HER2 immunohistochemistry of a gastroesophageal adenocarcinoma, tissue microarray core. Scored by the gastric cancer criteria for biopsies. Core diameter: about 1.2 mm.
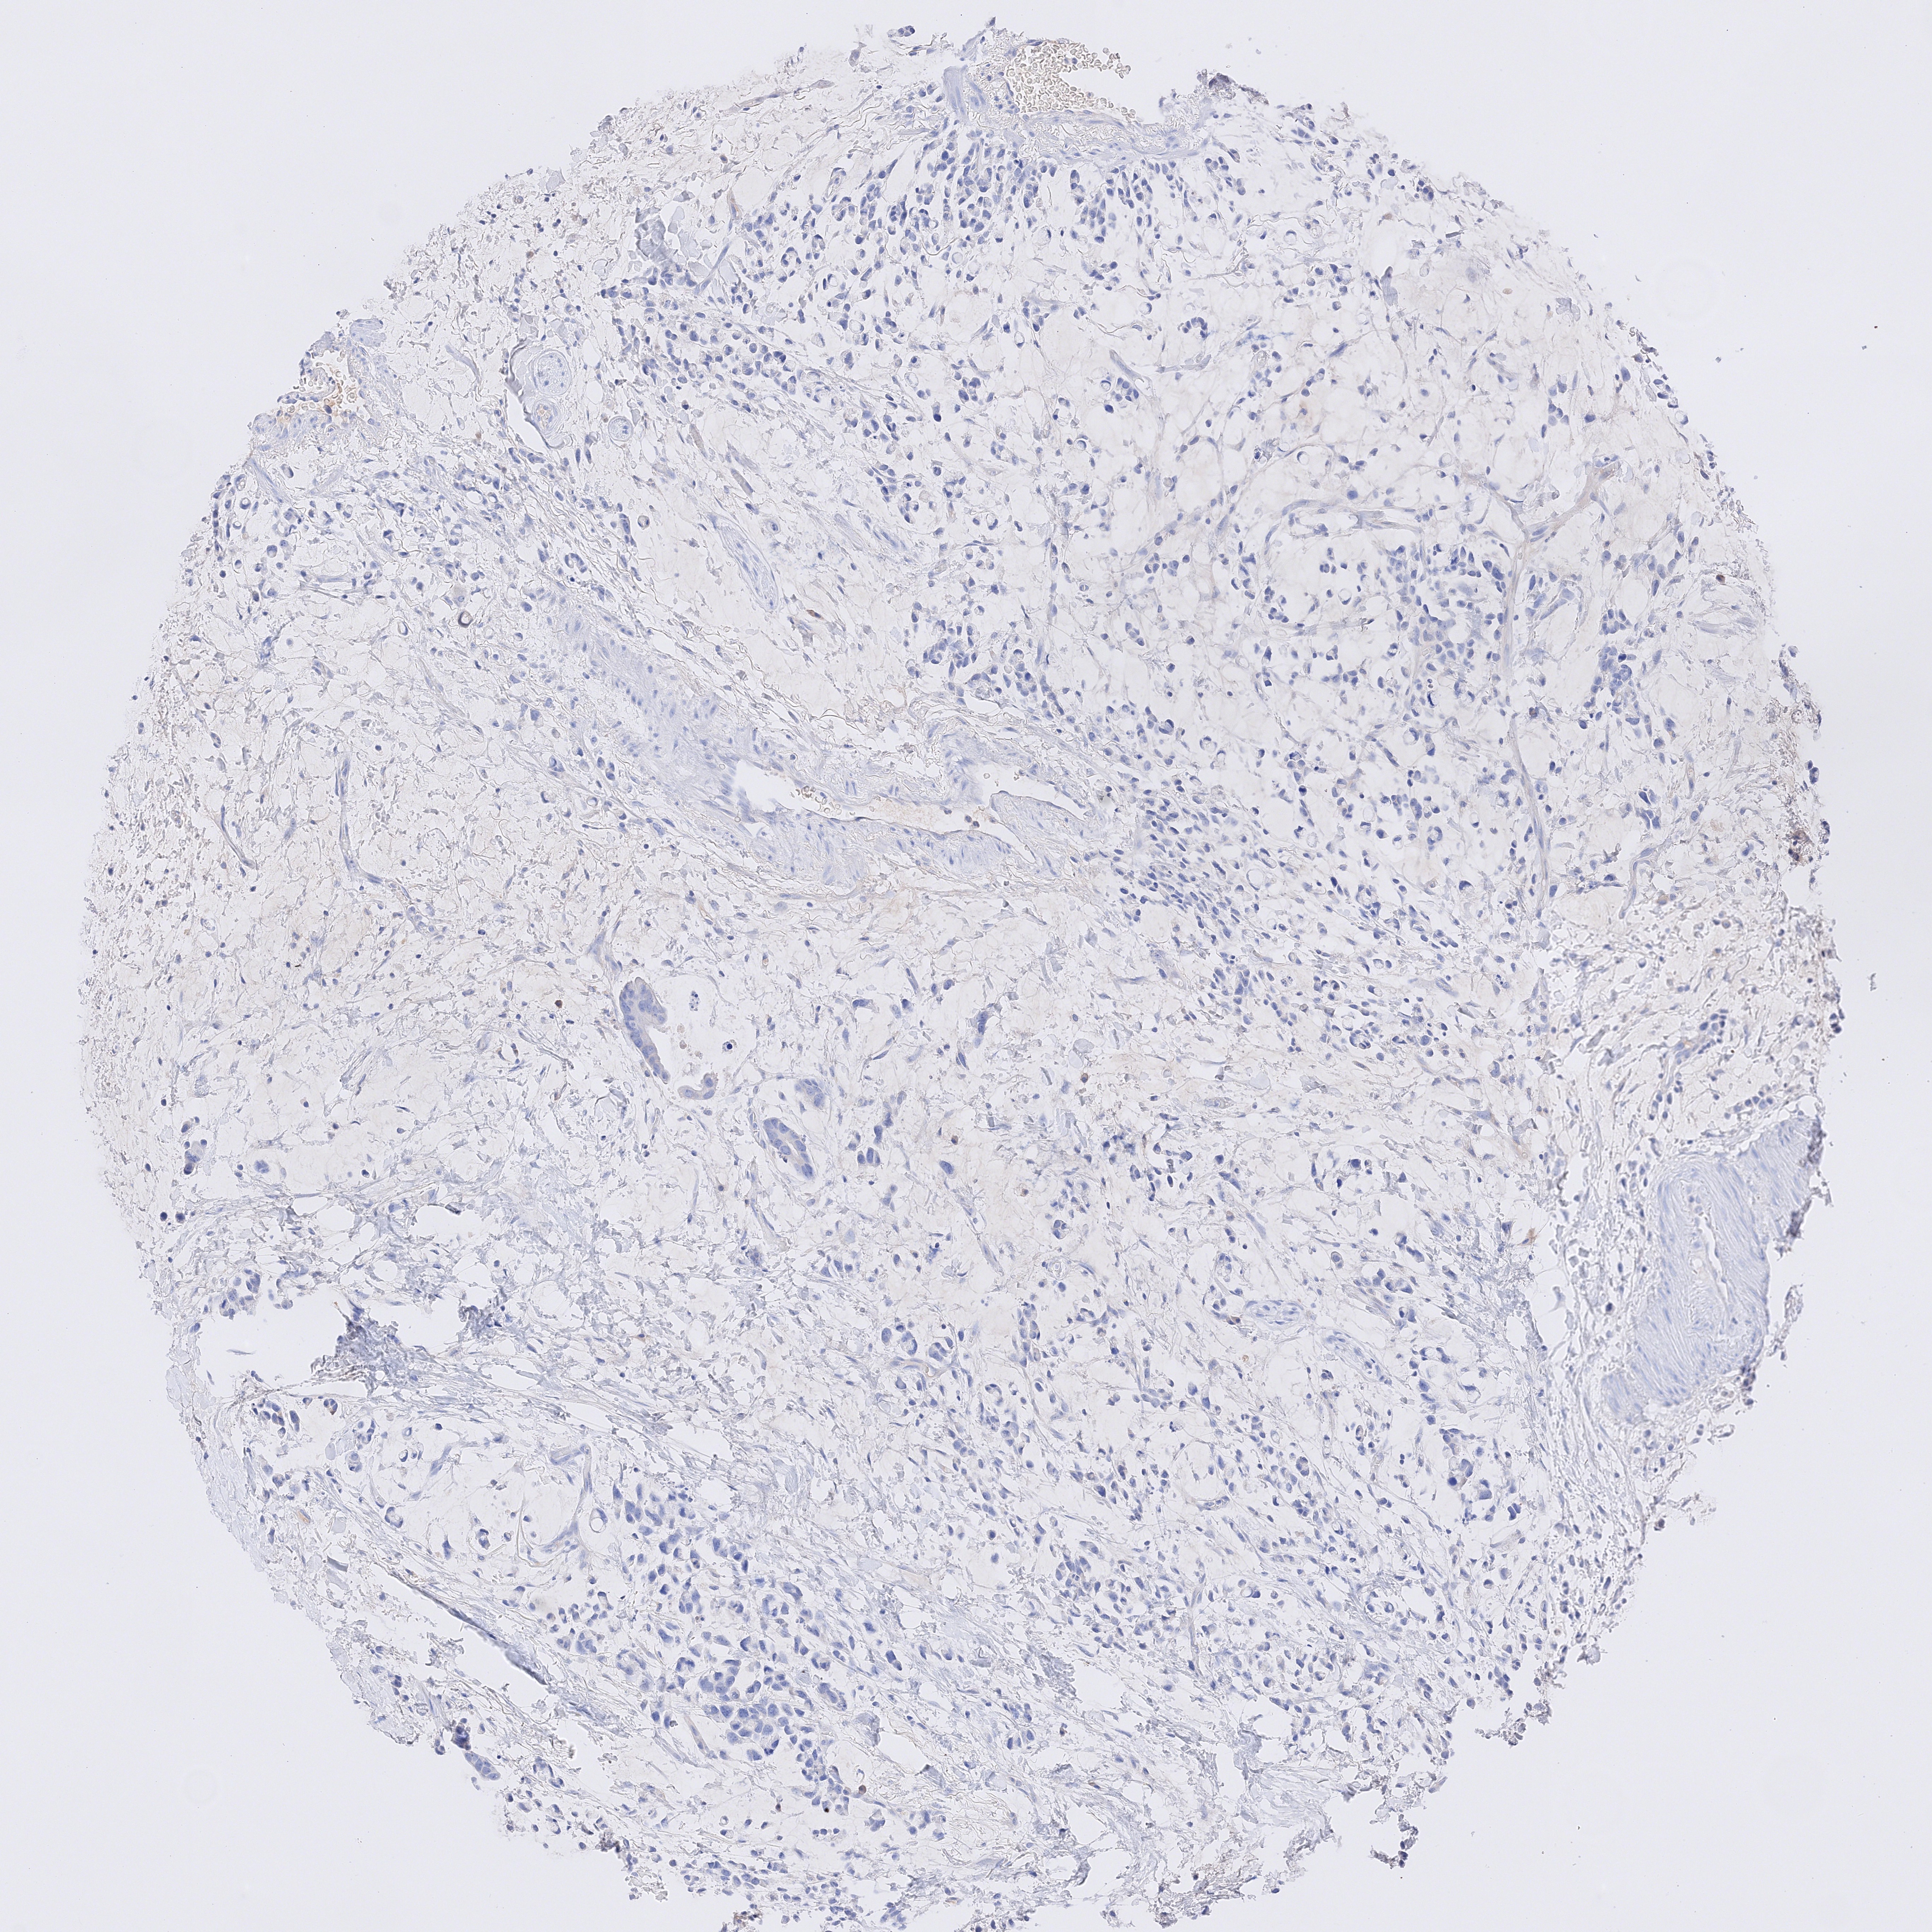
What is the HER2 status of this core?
HER2 status: negative.